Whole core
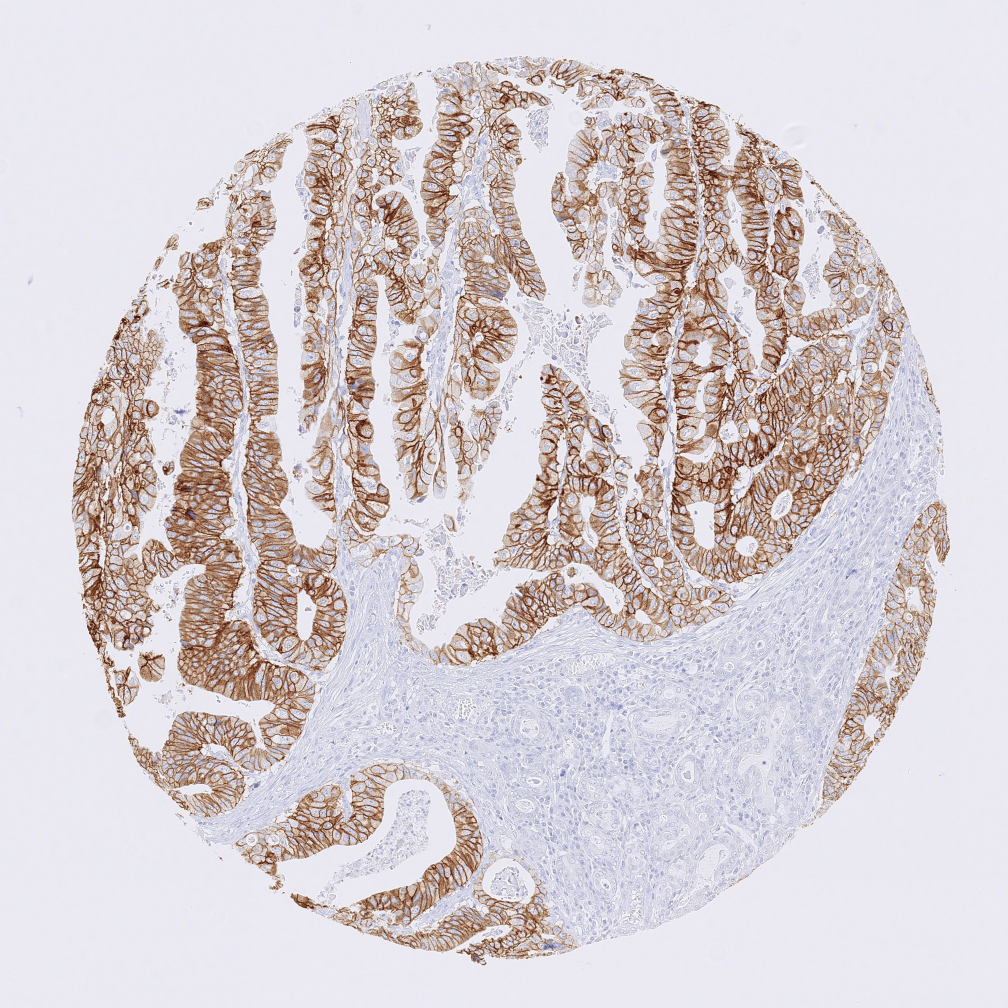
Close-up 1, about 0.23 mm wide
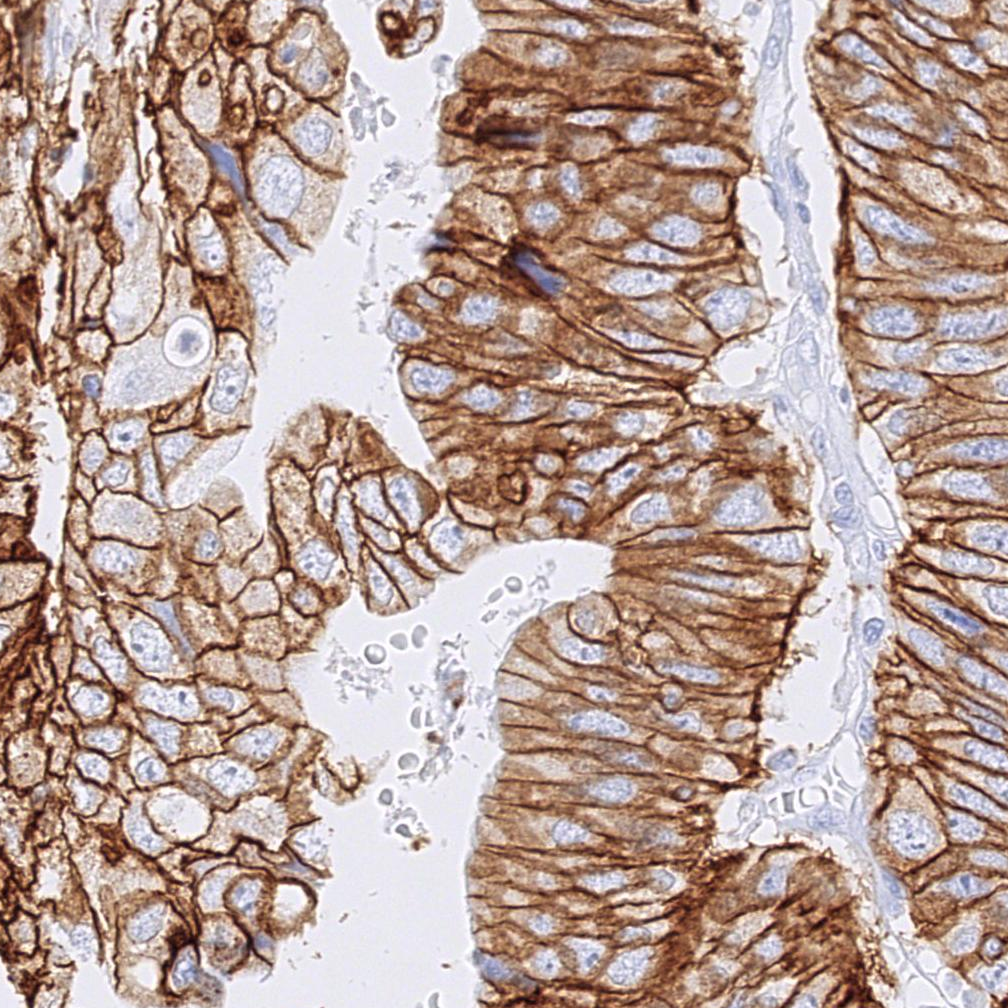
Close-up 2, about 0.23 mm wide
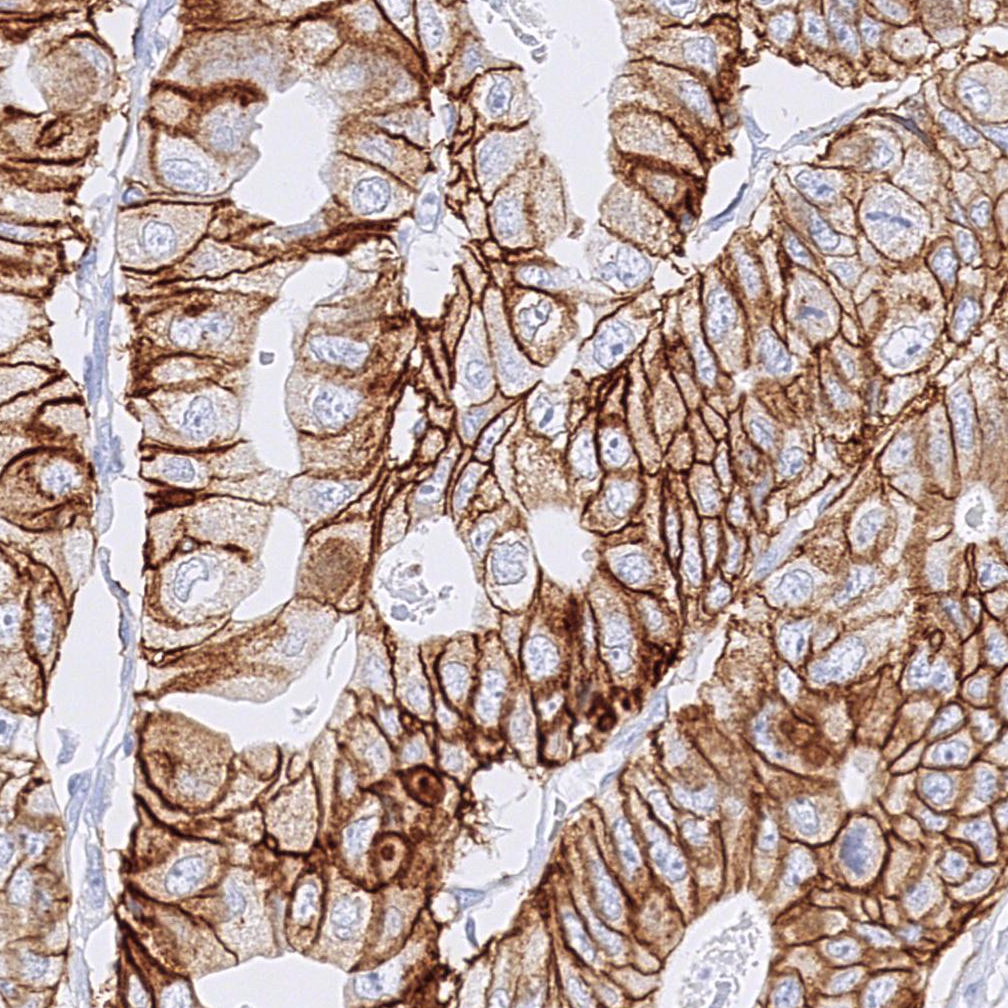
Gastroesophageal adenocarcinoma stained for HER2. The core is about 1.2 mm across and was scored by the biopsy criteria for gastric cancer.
HER2 score: 3+
Interpretation: positive